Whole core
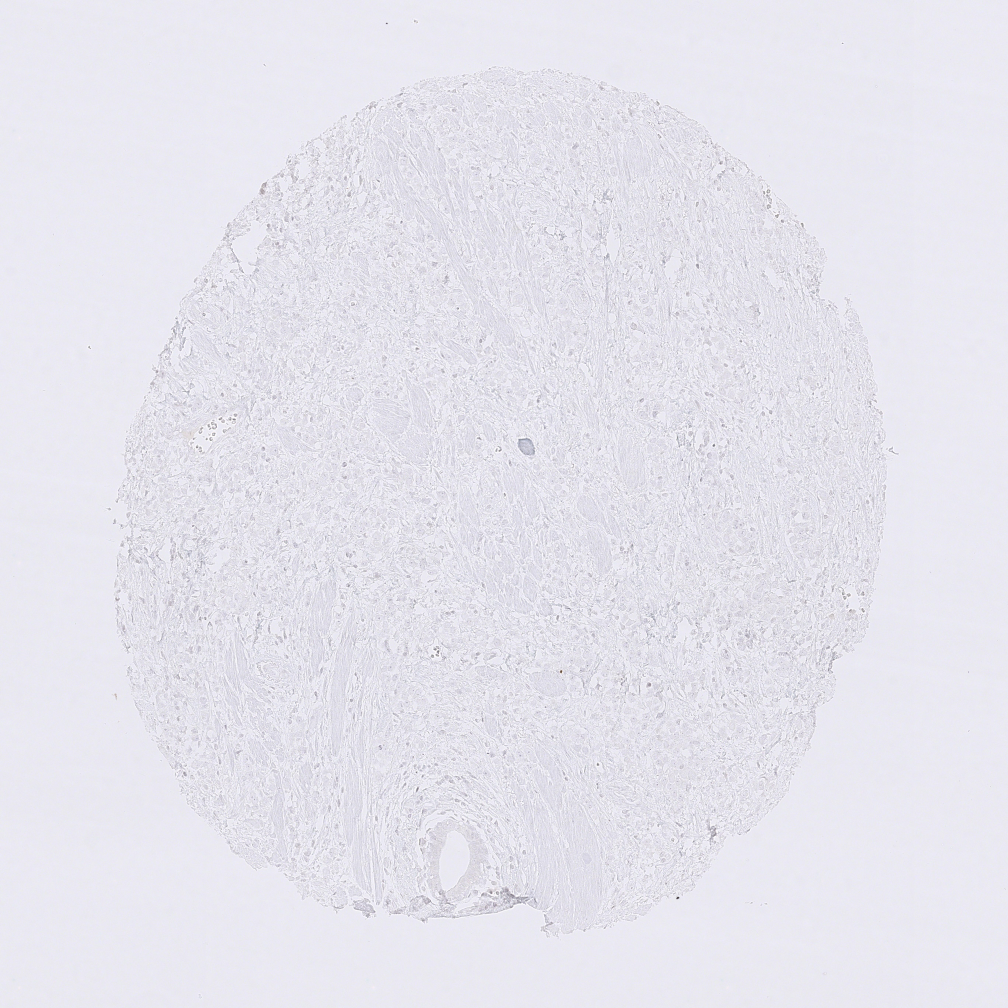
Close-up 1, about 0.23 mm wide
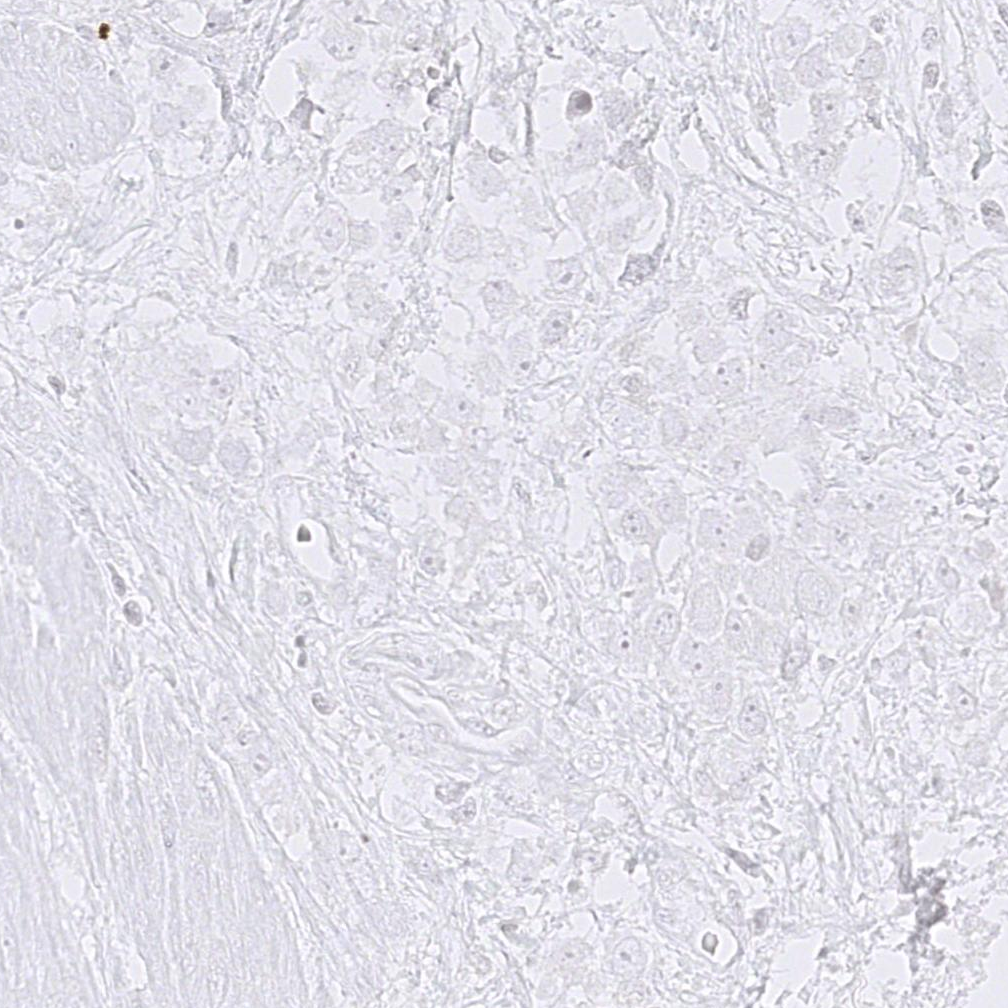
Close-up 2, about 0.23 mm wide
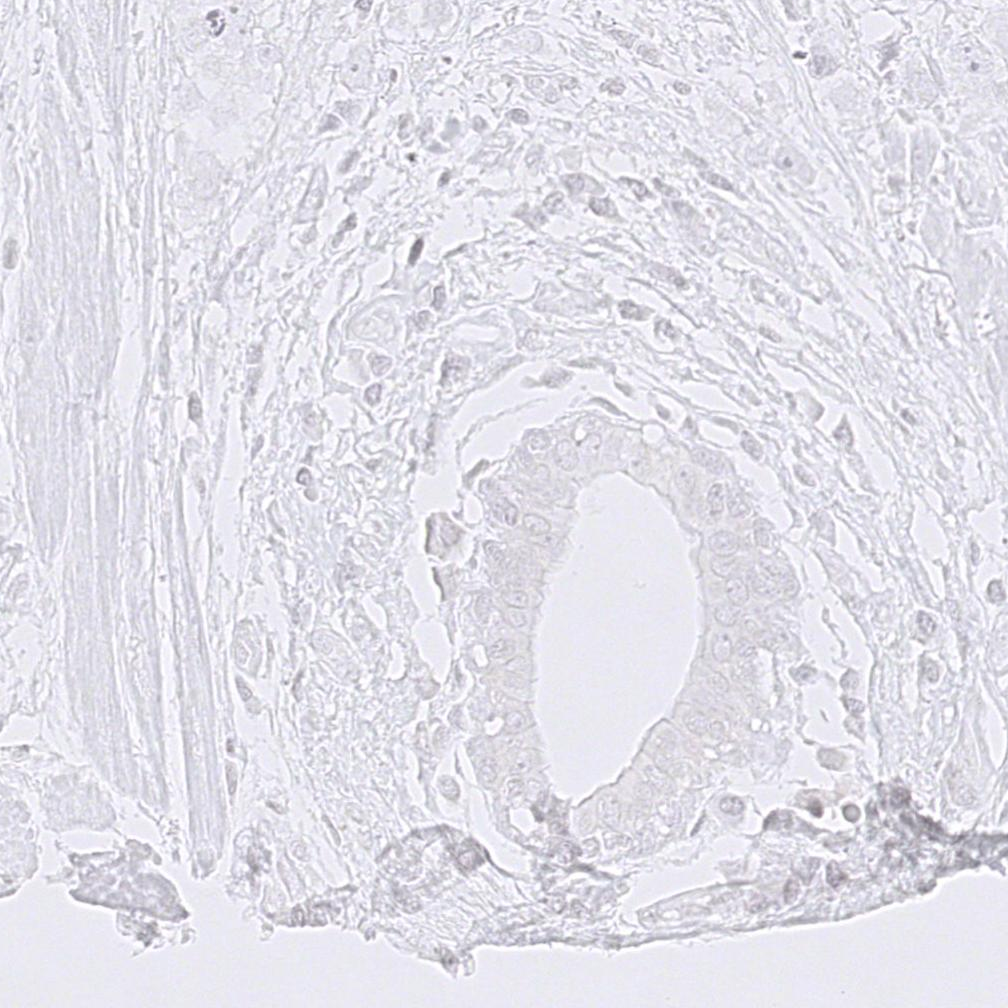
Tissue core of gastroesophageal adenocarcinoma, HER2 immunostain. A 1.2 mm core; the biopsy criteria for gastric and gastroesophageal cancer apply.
HER2 IHC score: 0
Interpretation: negative